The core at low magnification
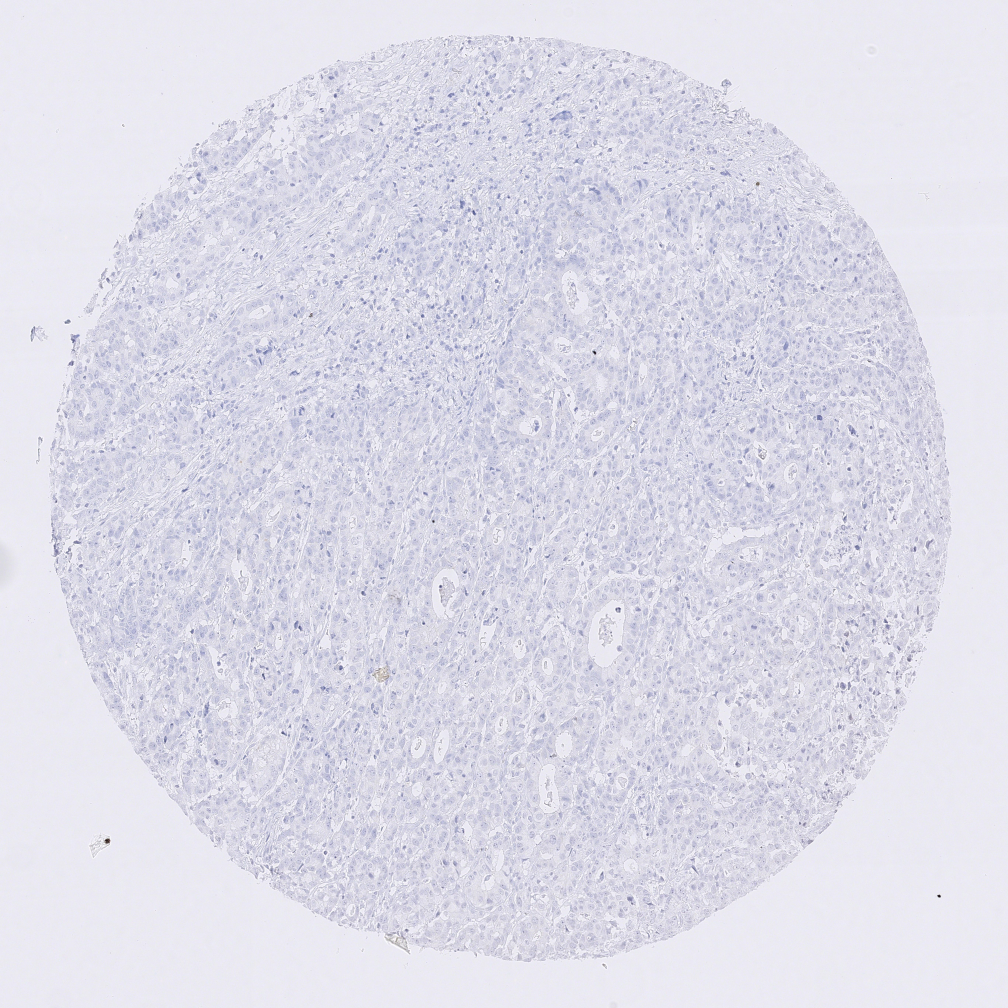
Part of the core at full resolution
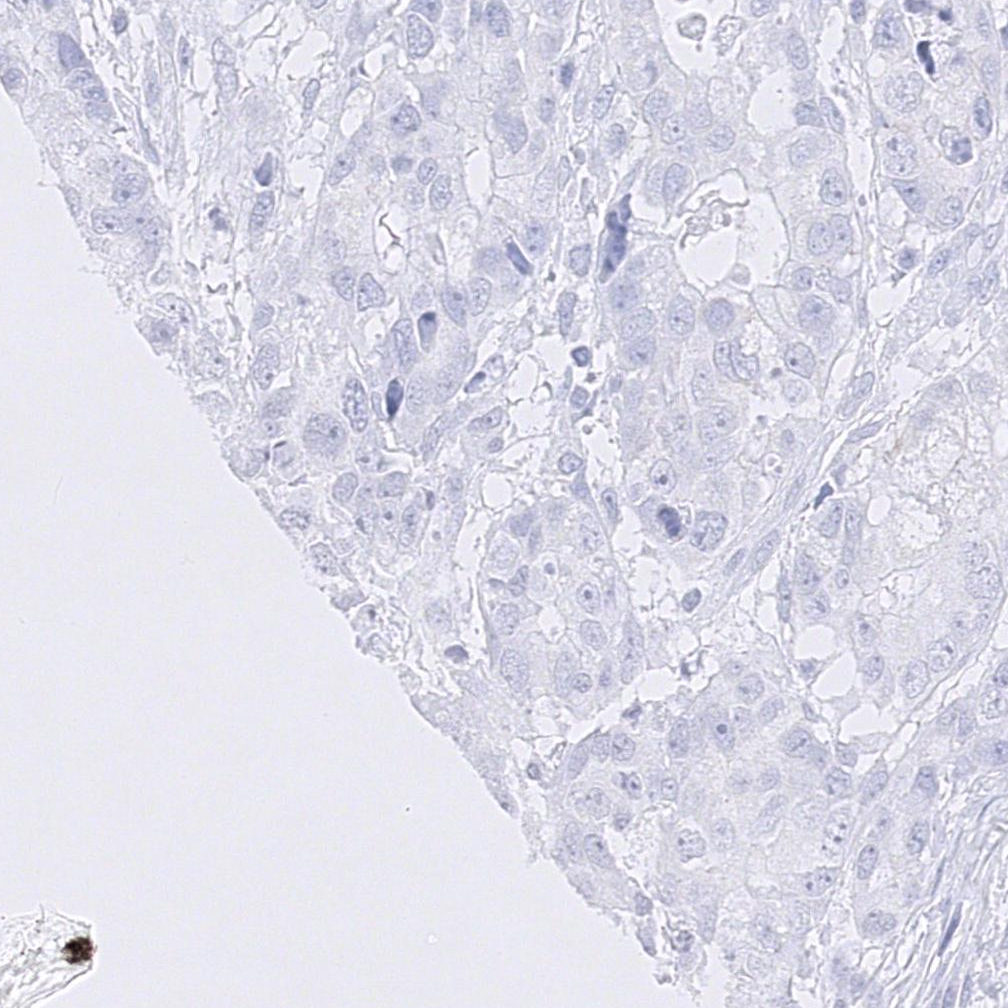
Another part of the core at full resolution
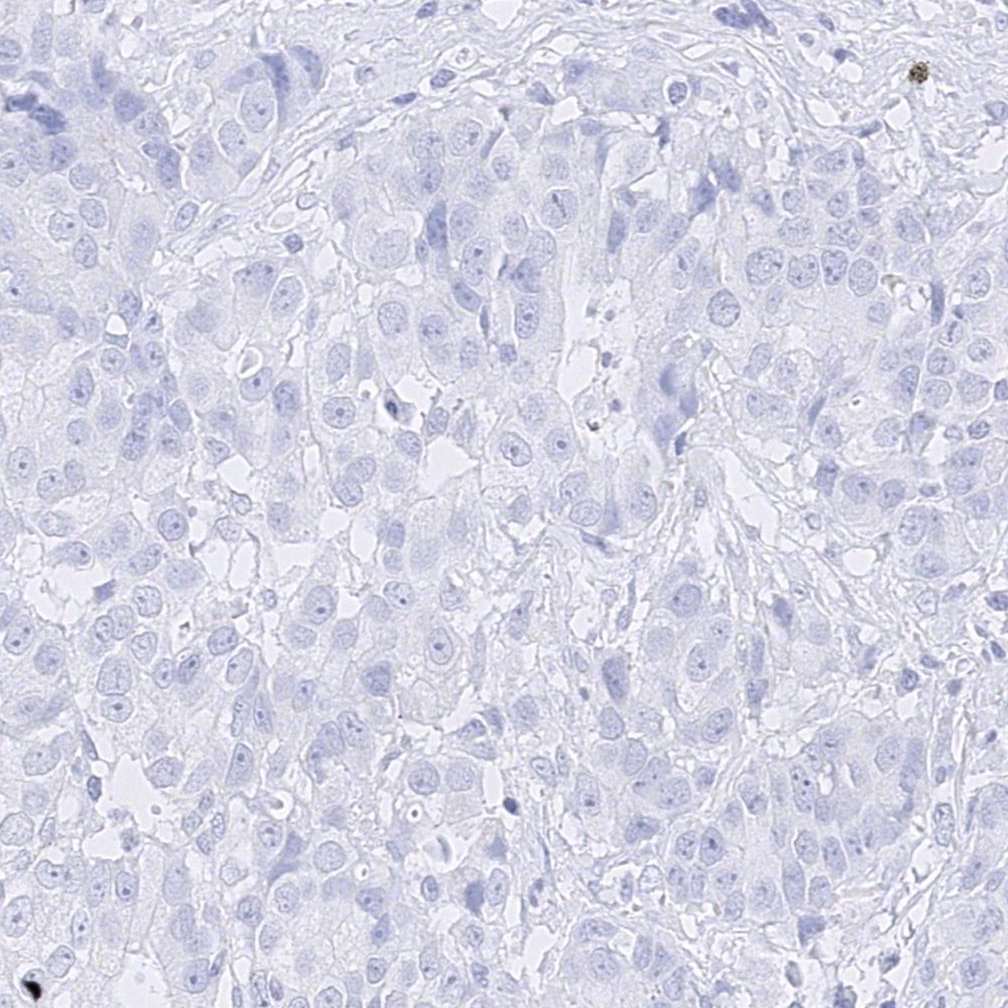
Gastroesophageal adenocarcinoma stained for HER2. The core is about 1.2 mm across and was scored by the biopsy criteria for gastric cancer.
HER2 score: 0
Interpretation: negative